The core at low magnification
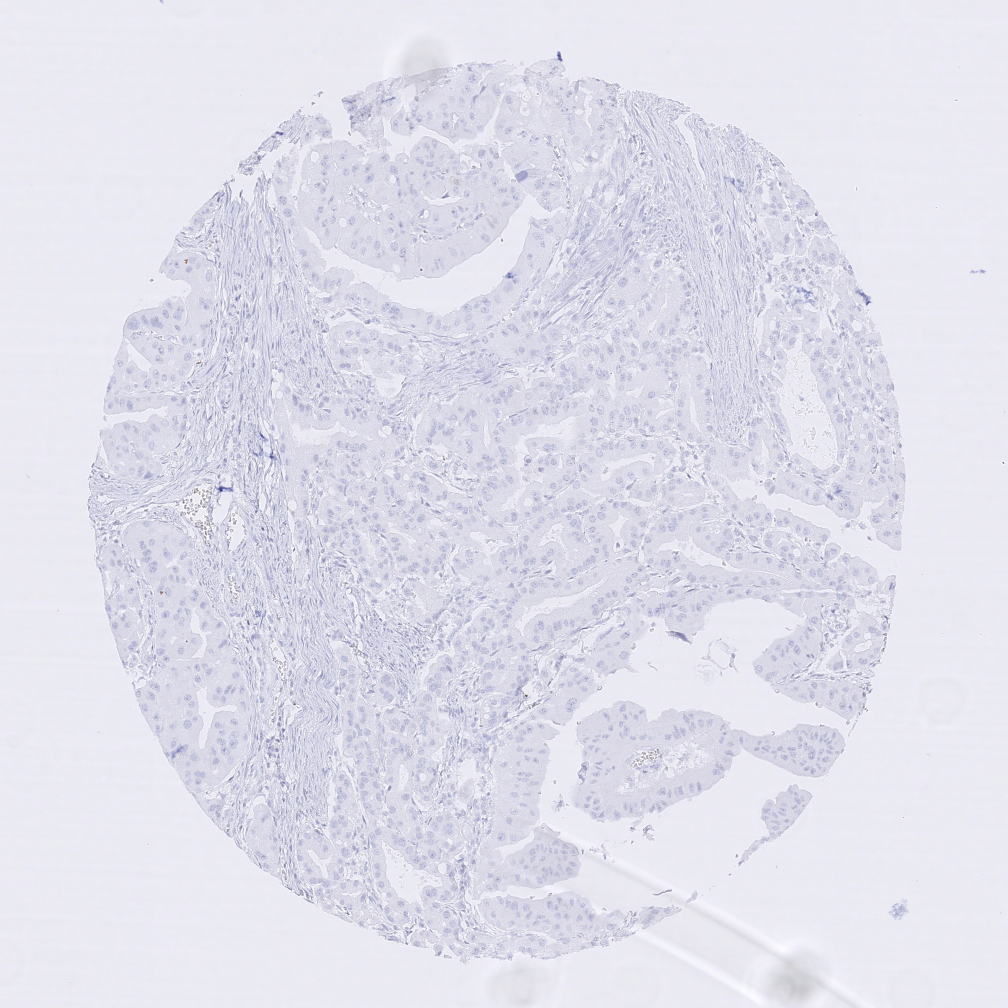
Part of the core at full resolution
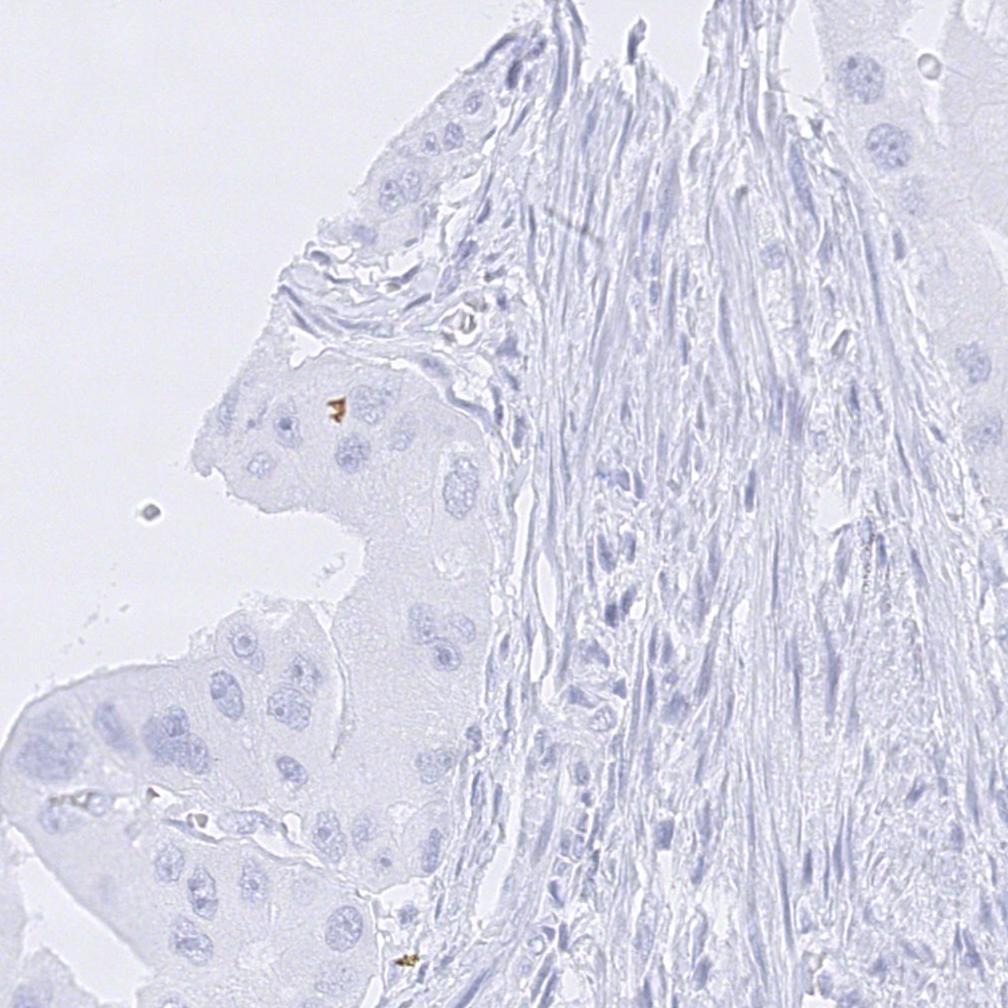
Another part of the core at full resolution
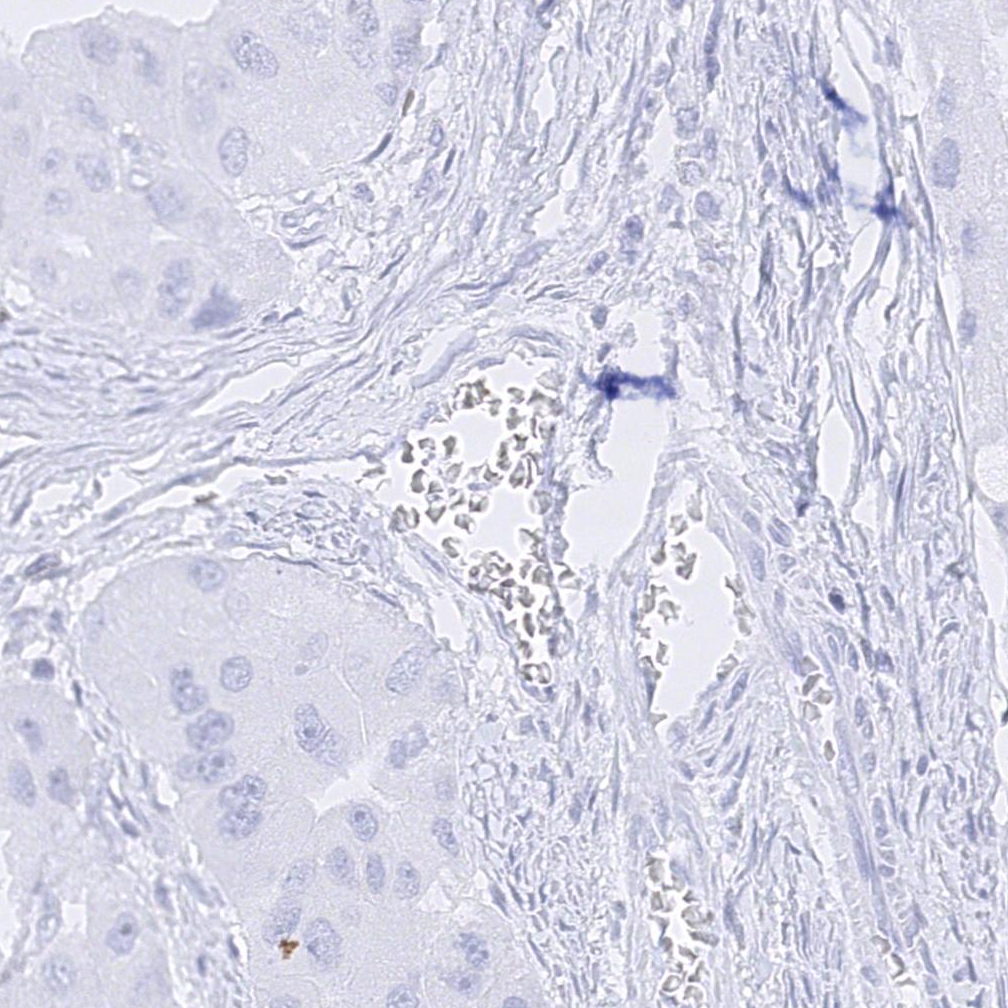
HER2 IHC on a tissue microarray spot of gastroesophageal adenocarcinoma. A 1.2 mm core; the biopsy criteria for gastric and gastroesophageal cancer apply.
Score 0, which is negative.